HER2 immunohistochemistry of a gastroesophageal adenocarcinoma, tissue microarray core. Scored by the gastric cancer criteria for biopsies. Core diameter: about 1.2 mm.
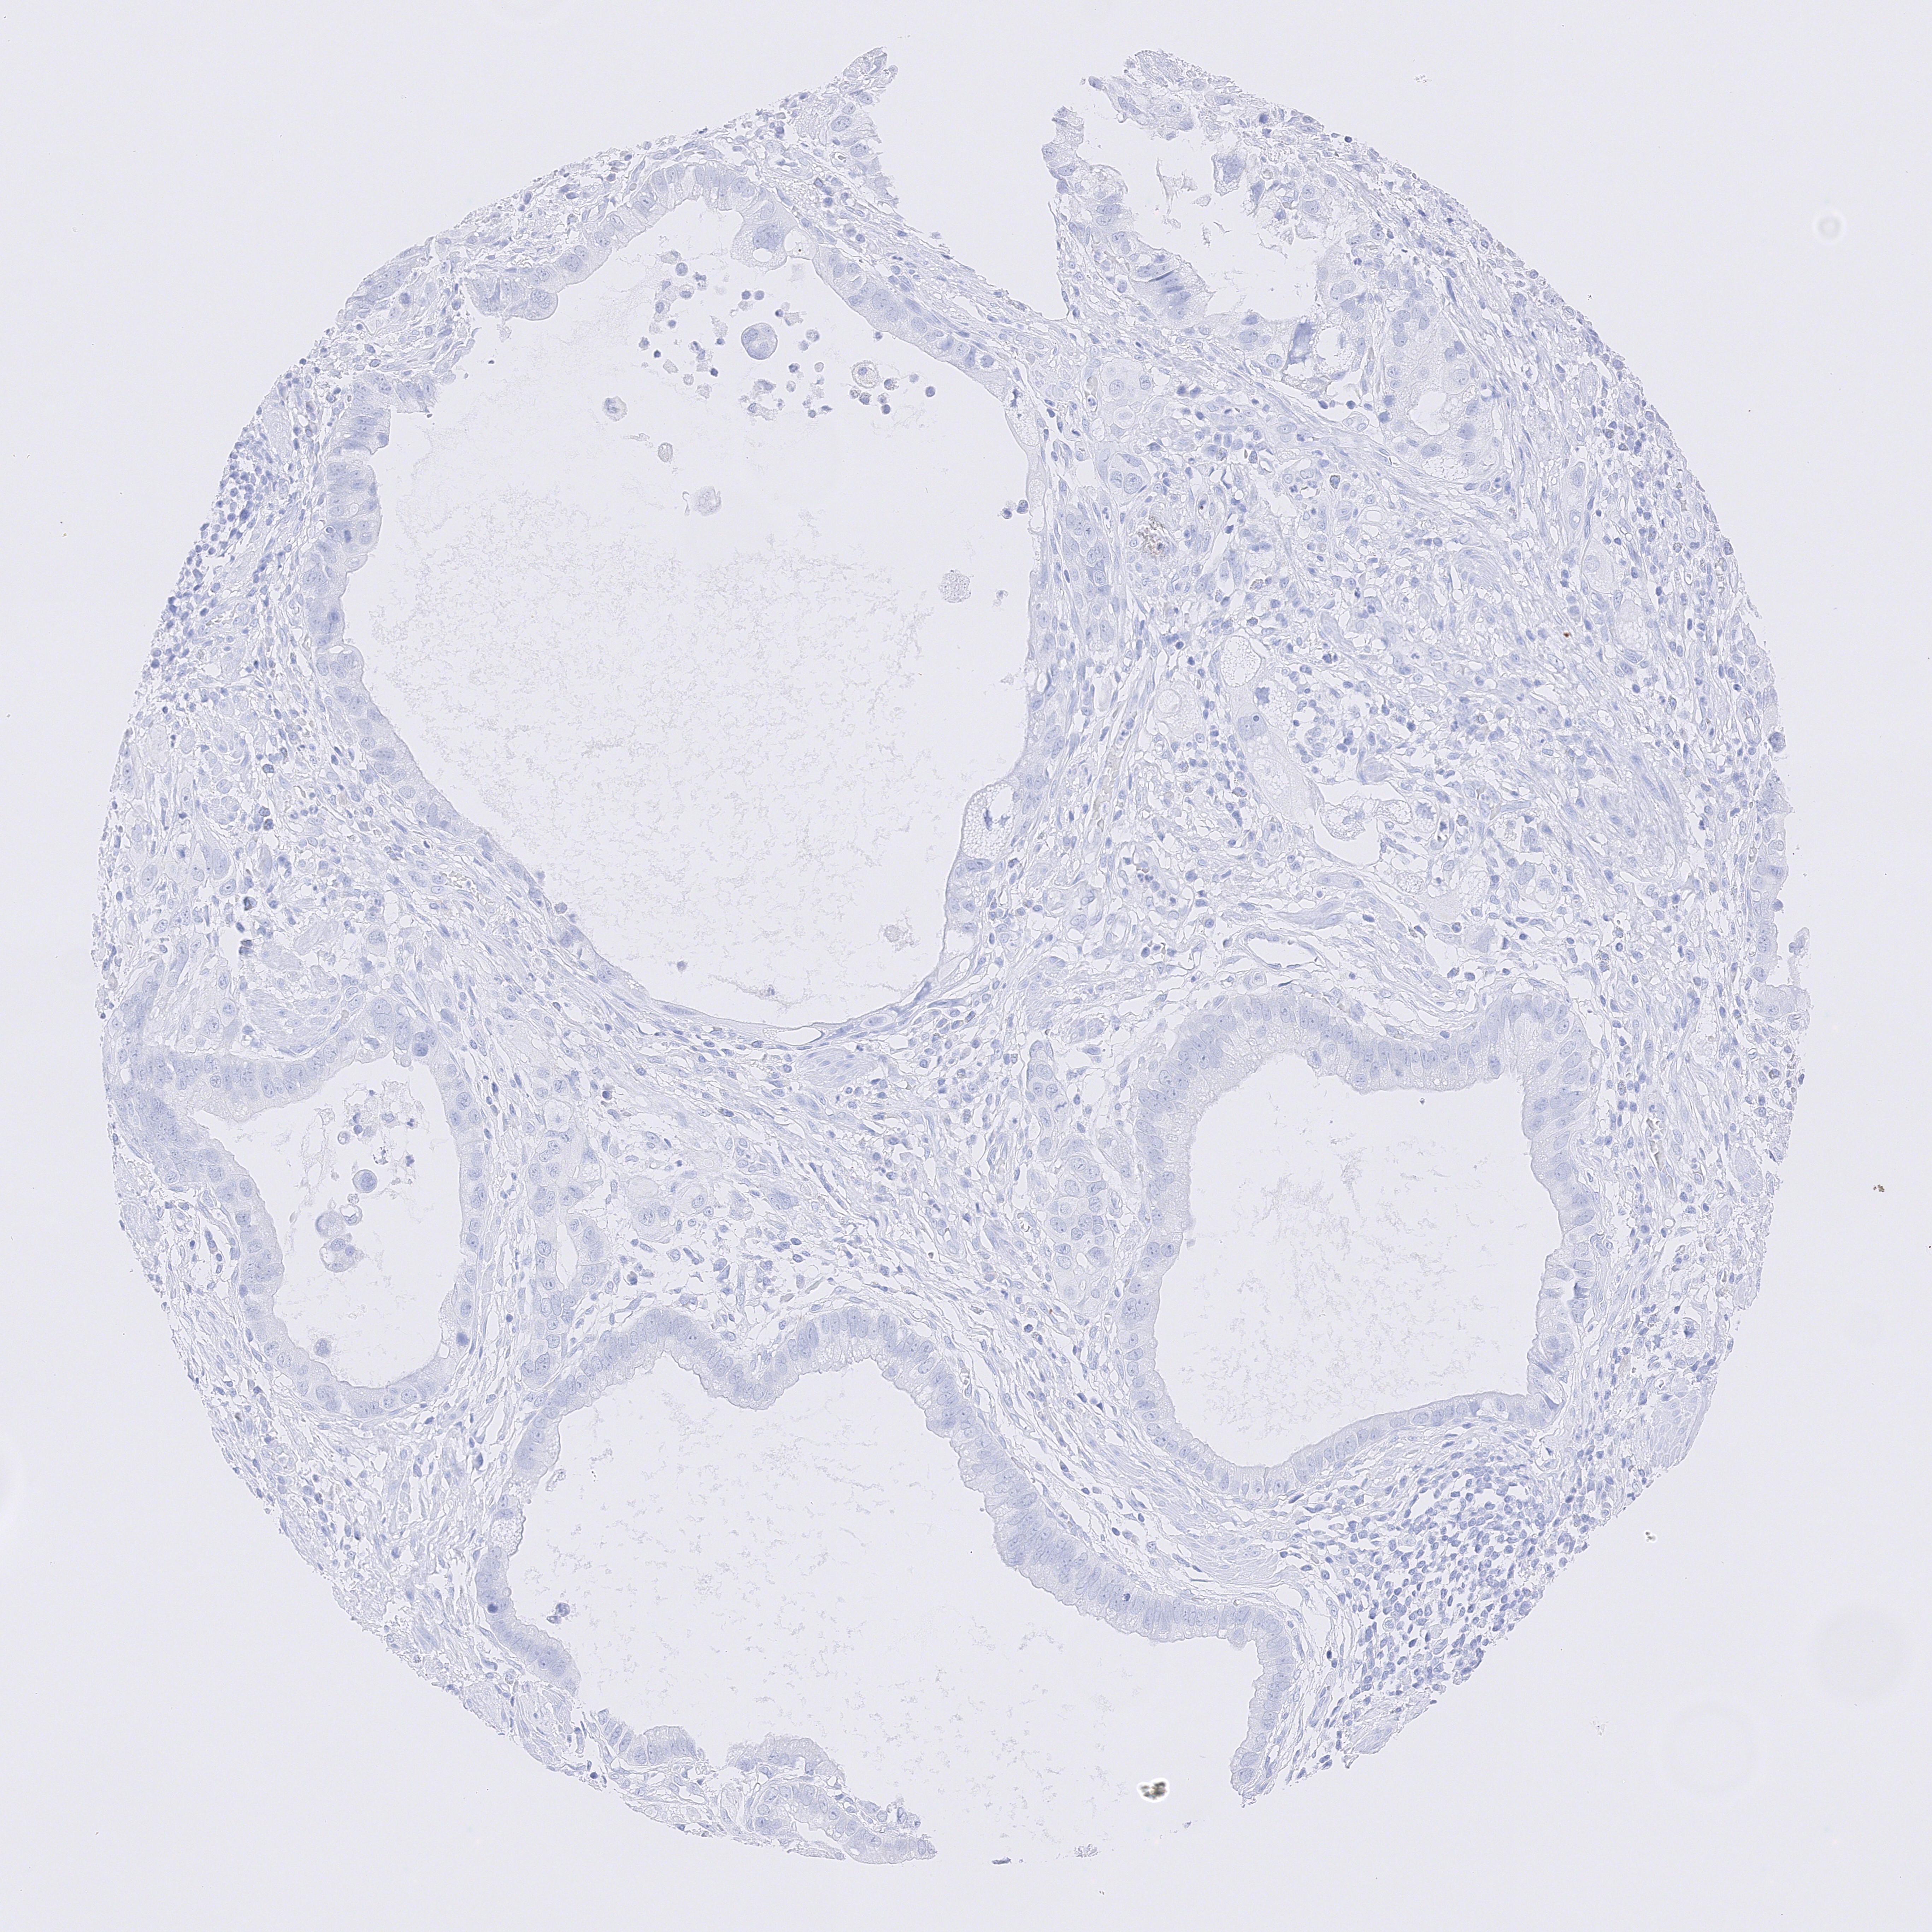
Score 0, which is negative.